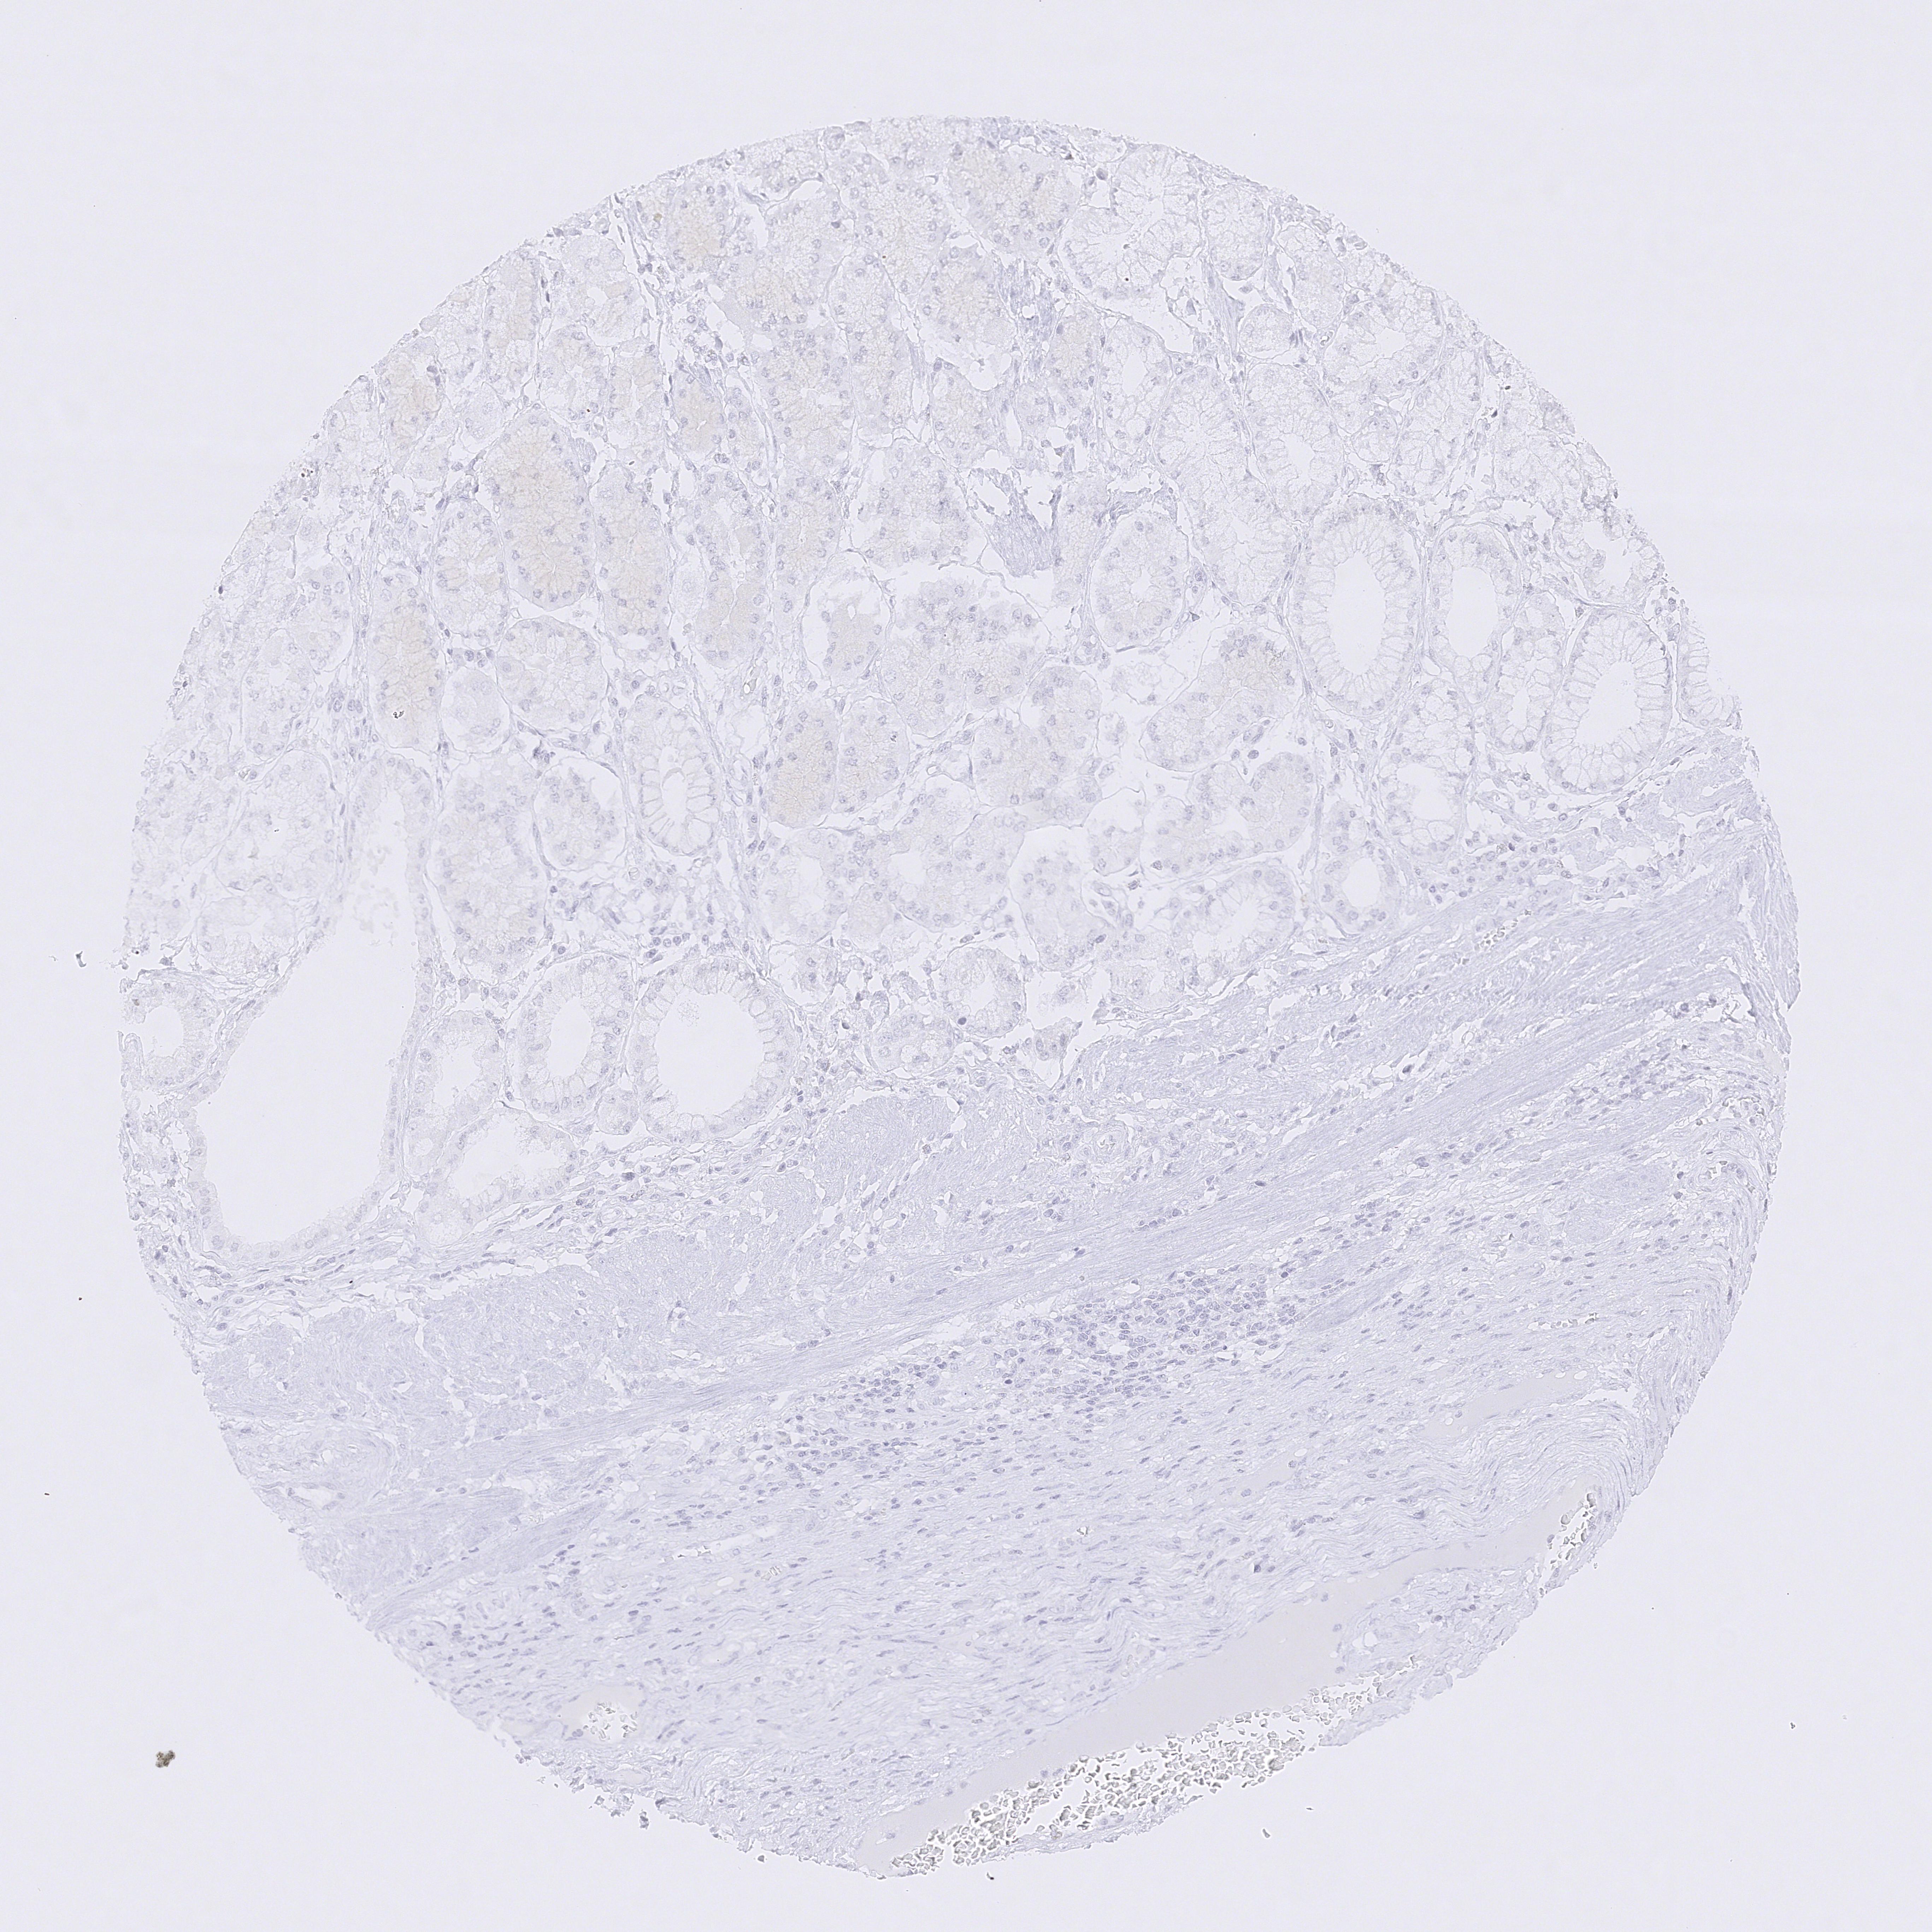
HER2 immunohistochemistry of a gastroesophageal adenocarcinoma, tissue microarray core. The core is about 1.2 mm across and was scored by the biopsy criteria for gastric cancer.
HER2 IHC score 0, negative.